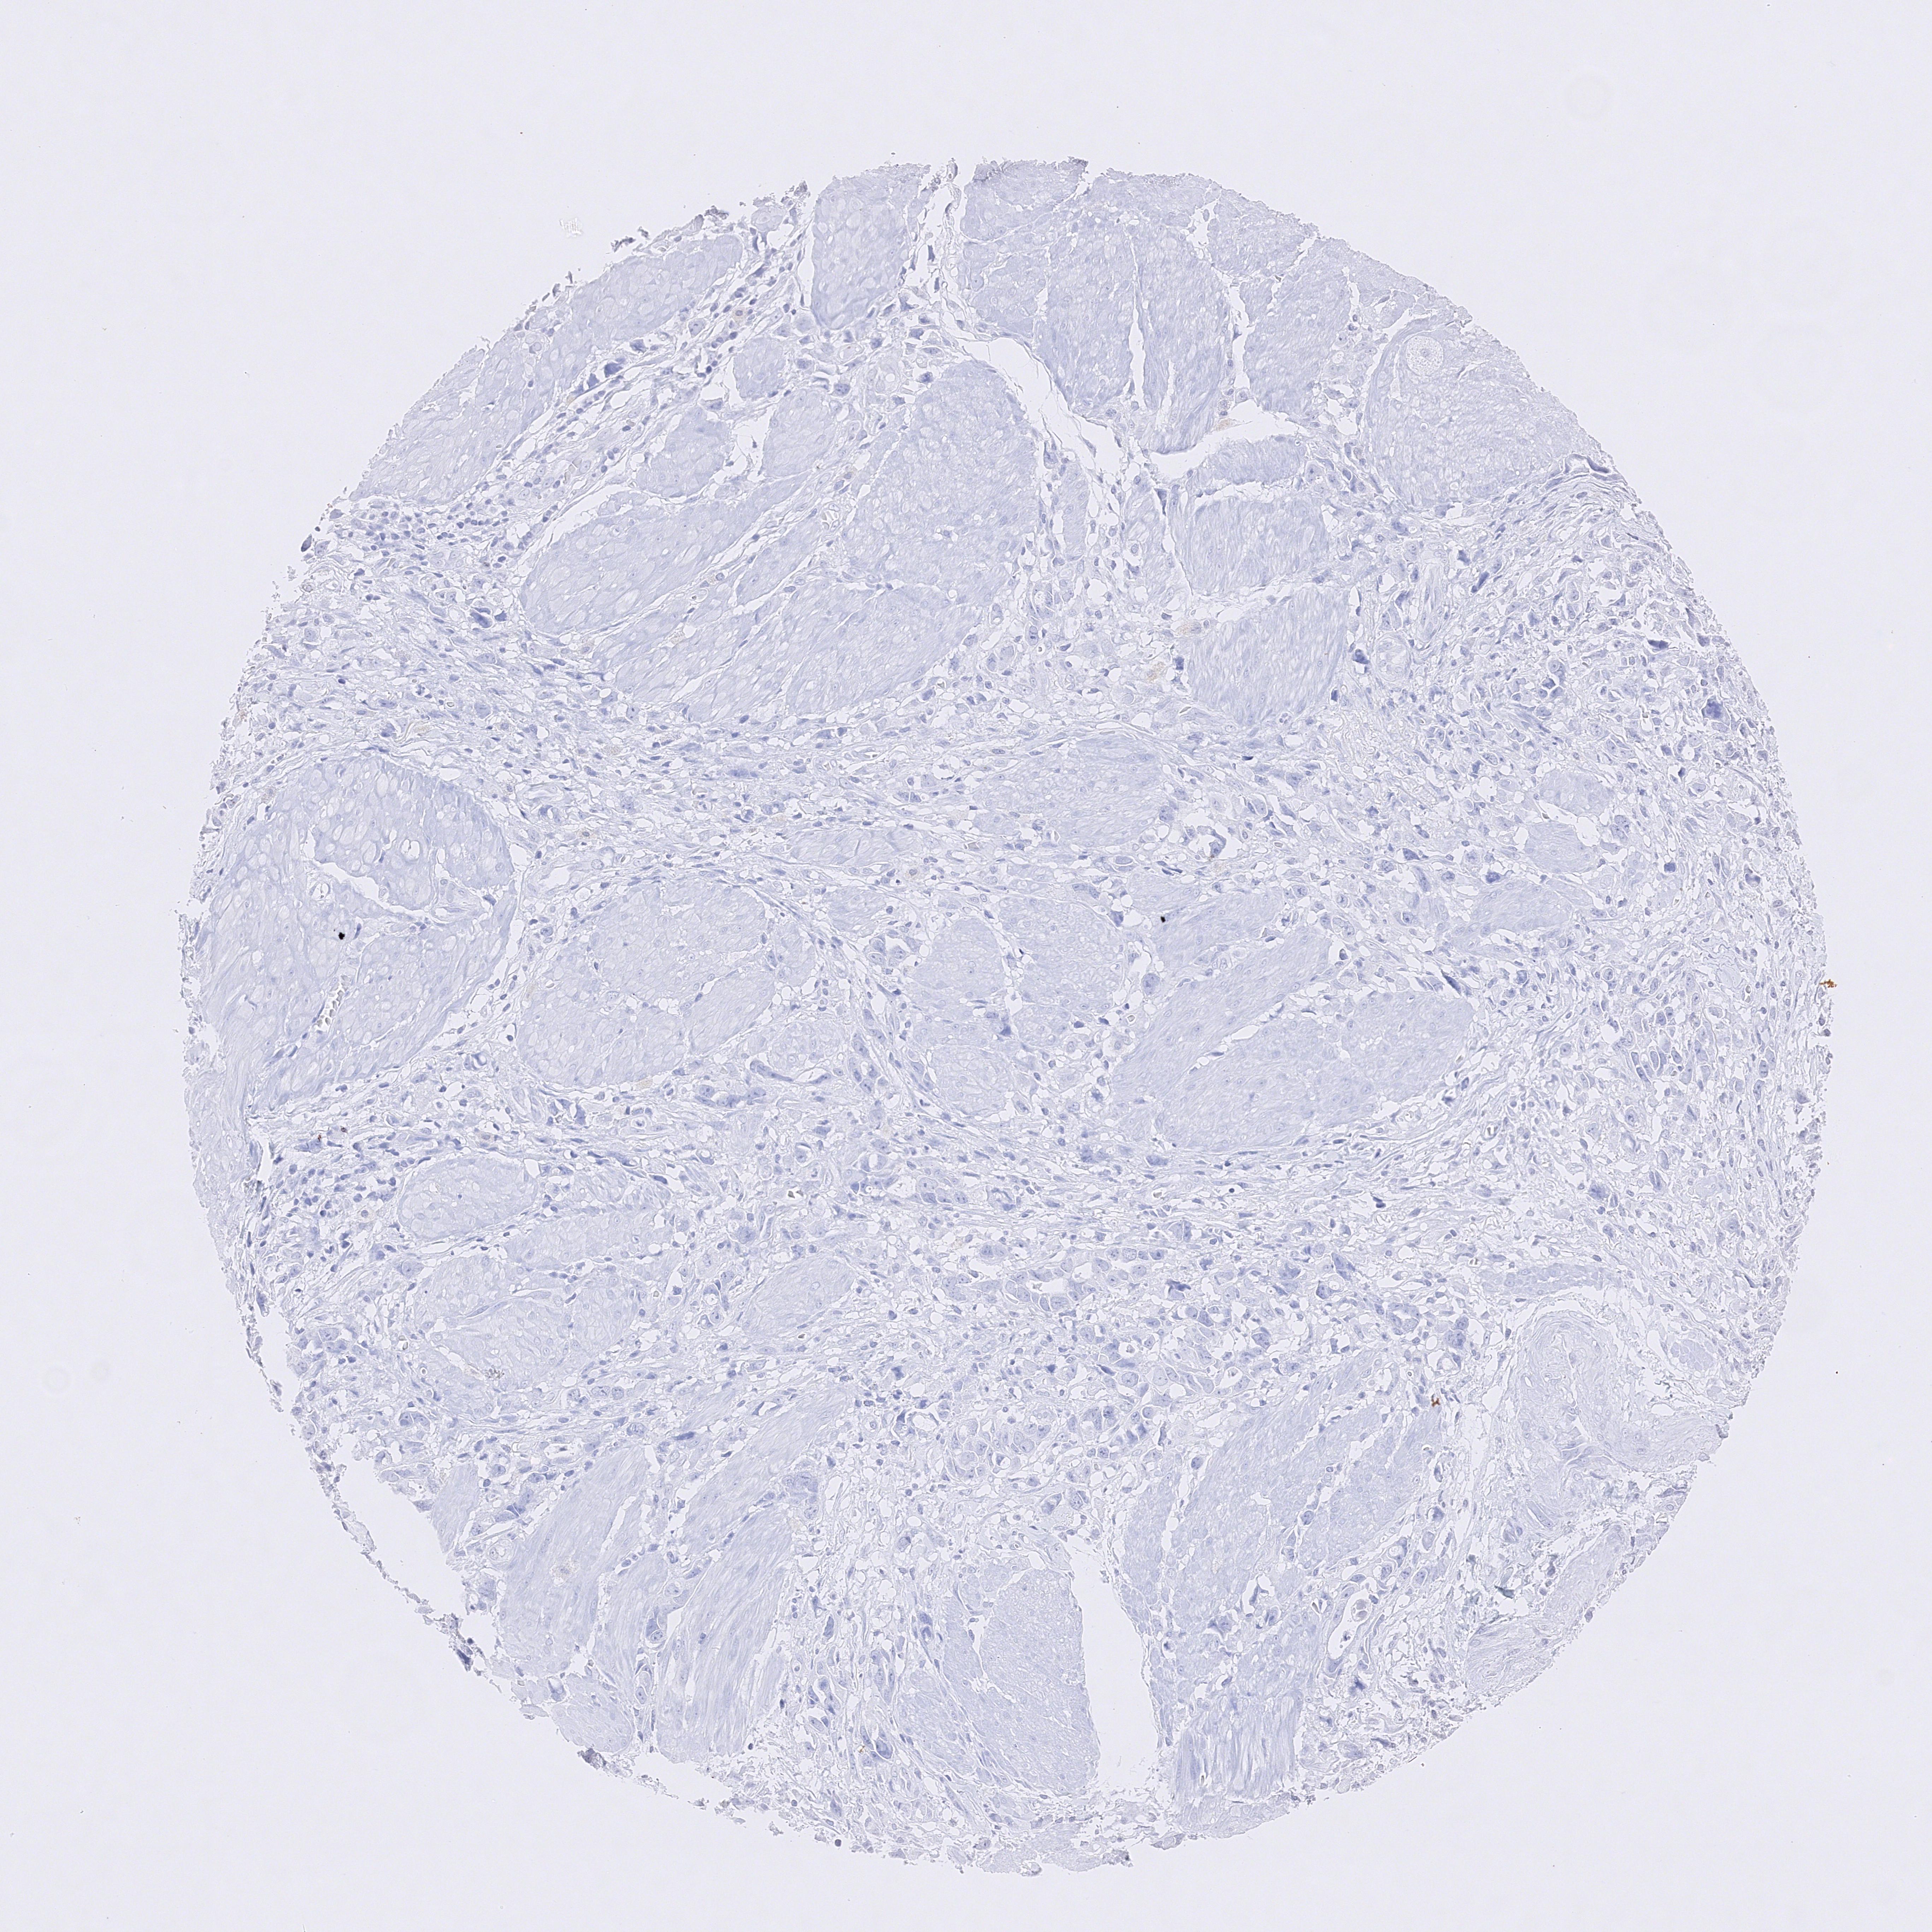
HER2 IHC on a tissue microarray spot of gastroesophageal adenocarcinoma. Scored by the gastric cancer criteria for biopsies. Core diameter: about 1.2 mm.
{"her2_ihc_score": "0", "interpretation": "negative"}